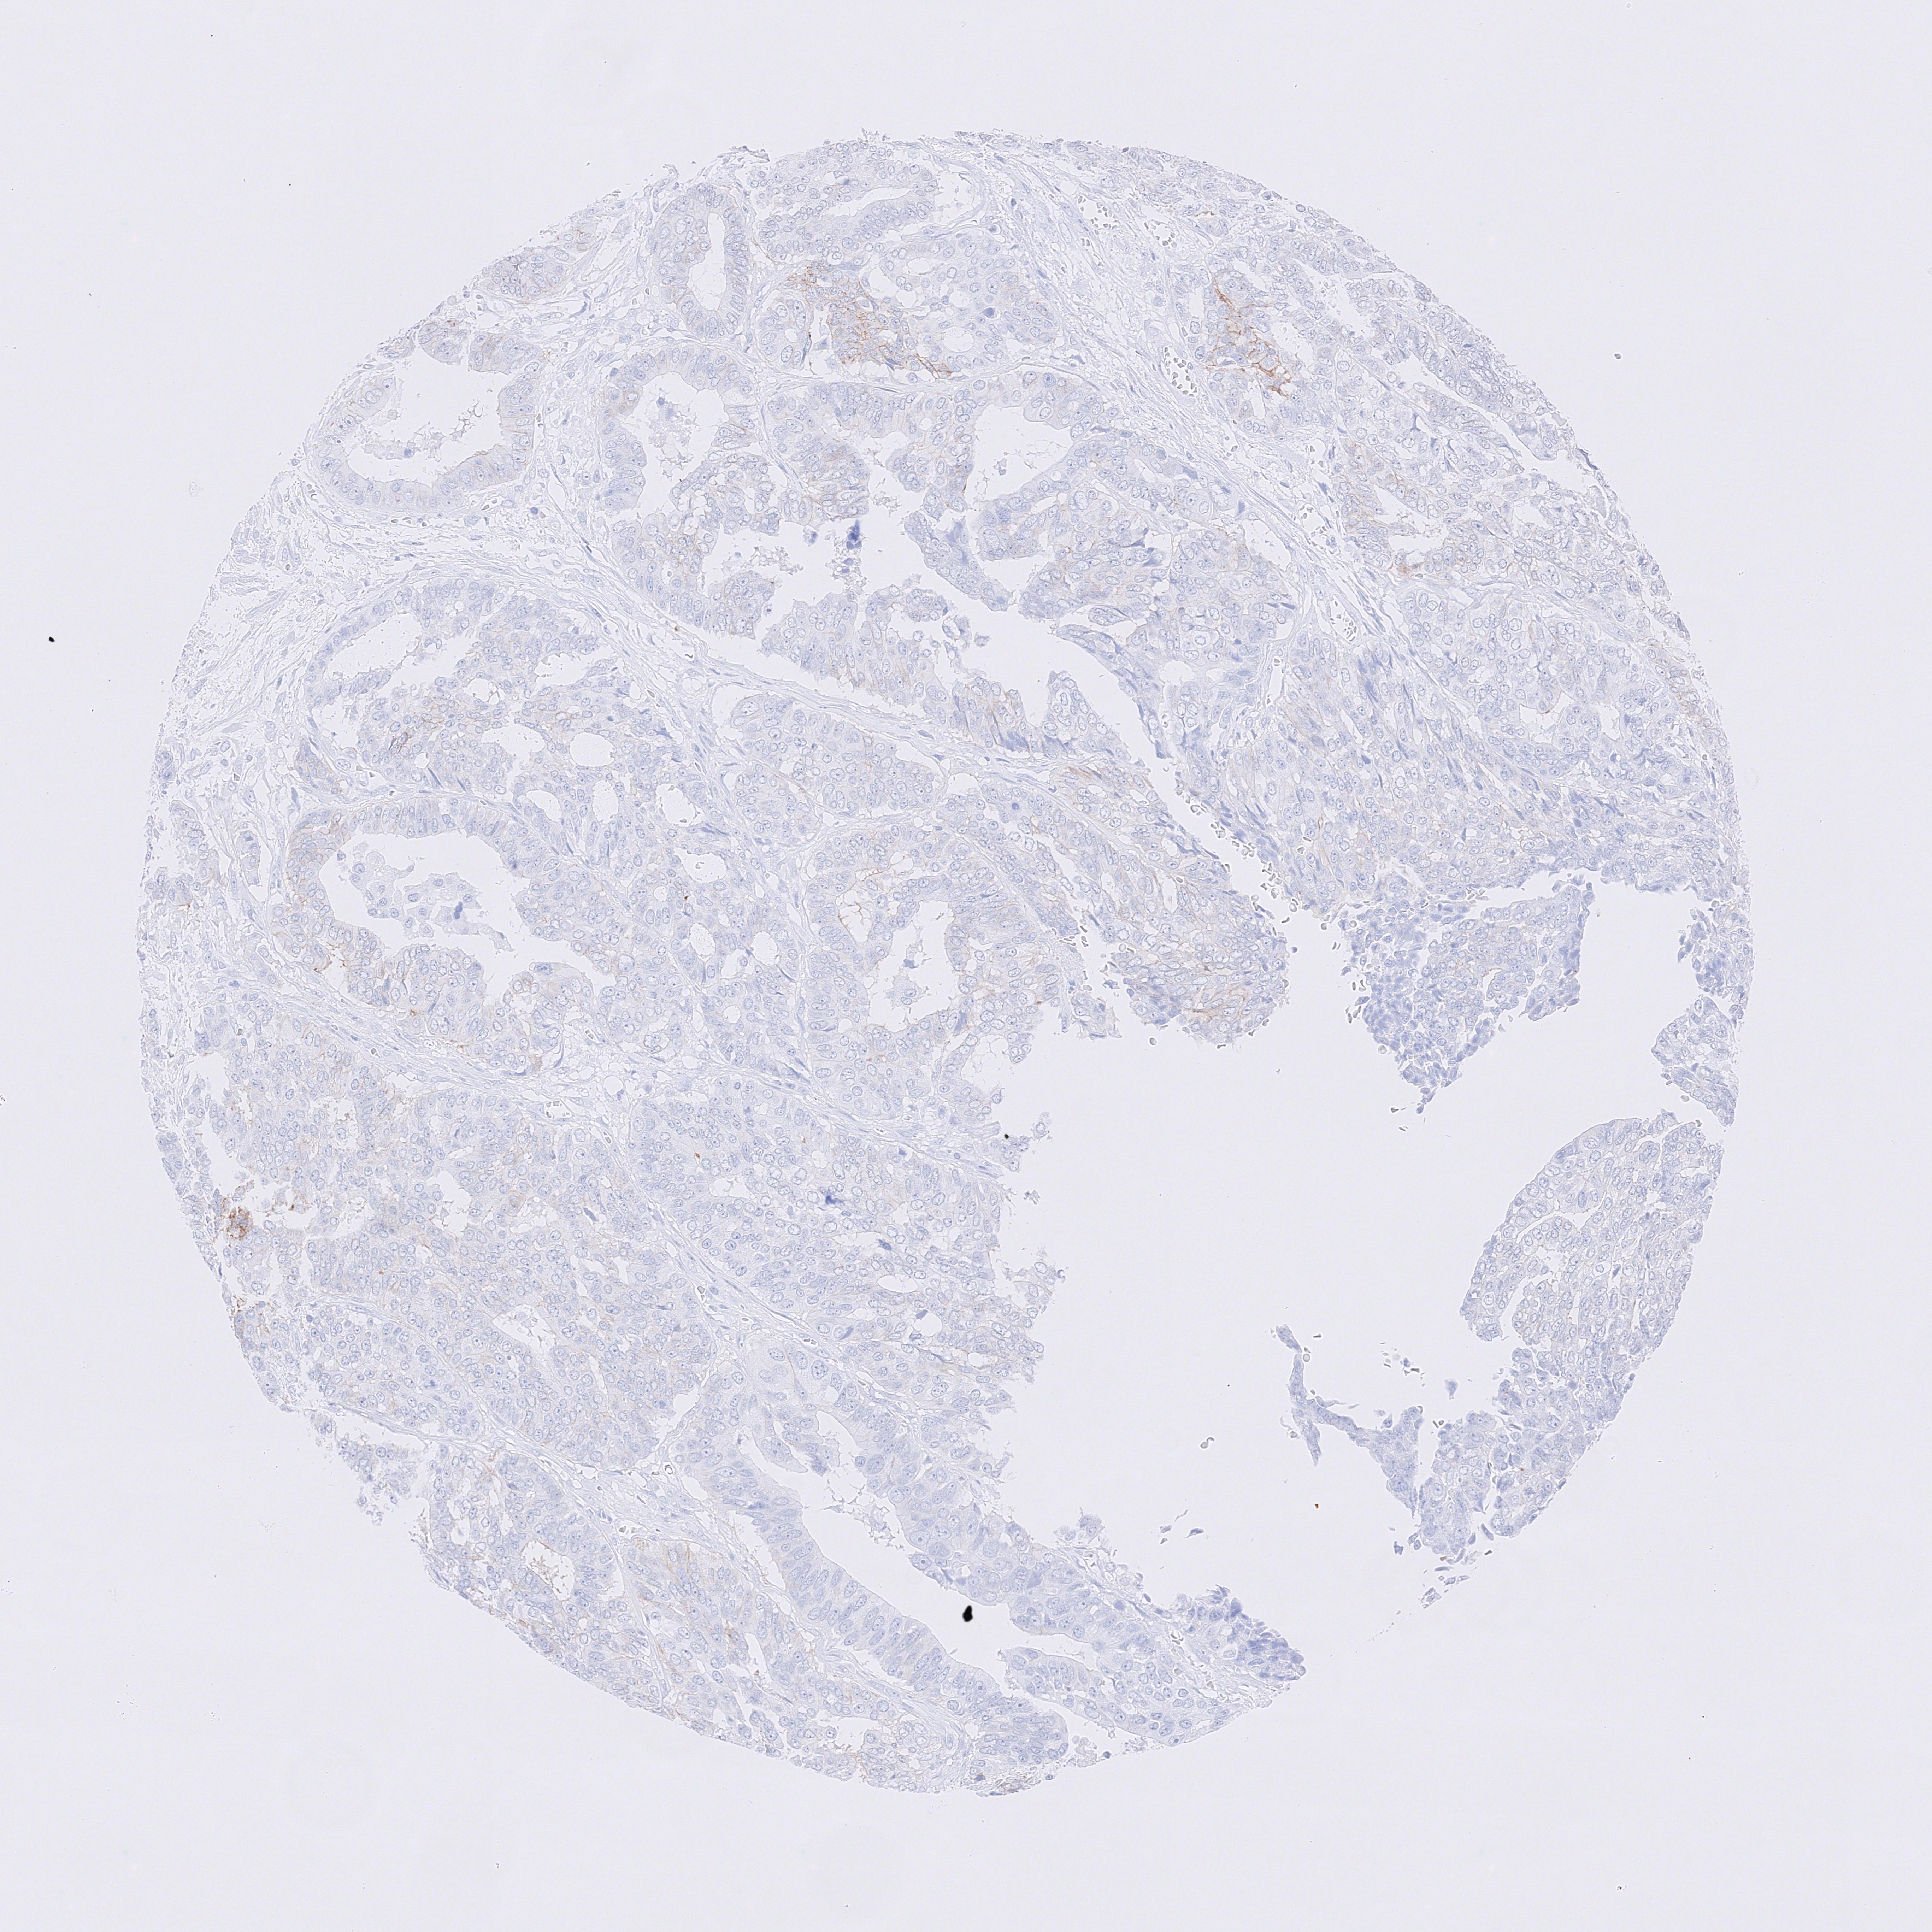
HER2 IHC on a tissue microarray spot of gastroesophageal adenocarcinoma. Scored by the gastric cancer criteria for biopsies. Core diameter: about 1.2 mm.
HER2 IHC score: 1+
Interpretation: negative